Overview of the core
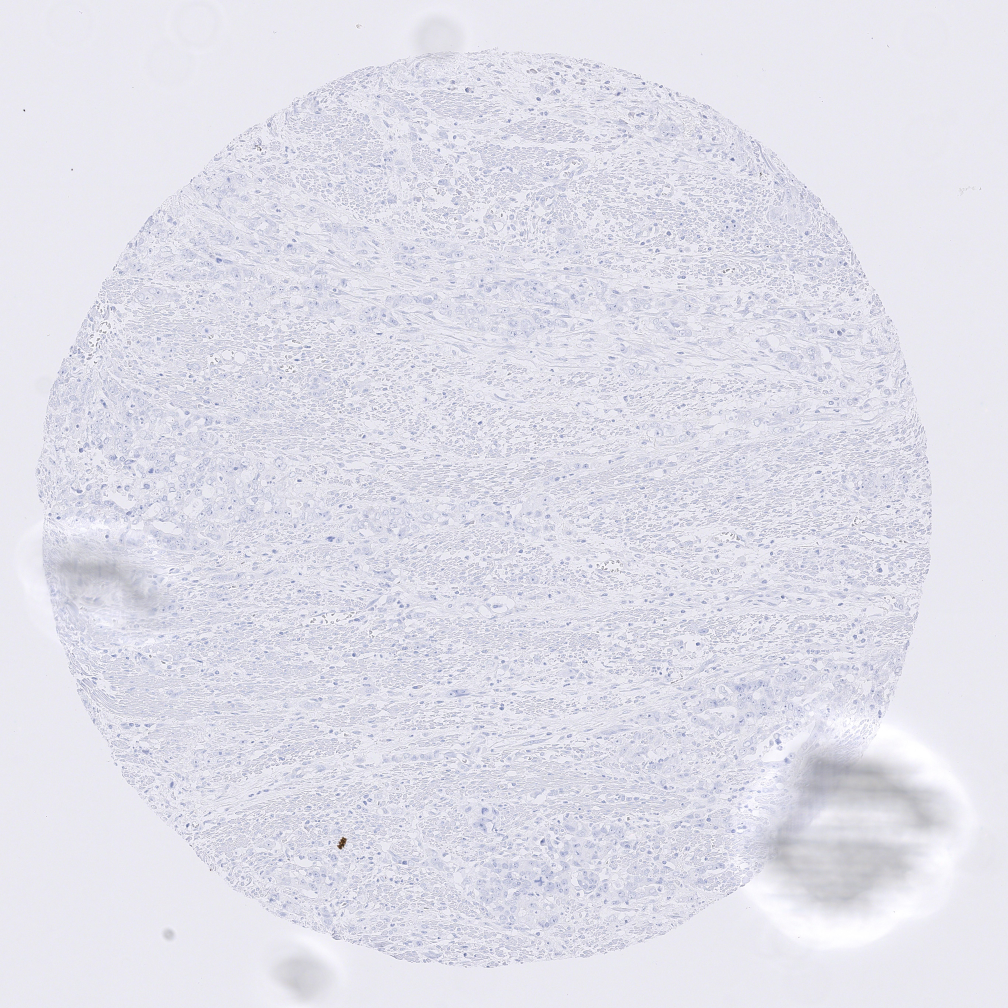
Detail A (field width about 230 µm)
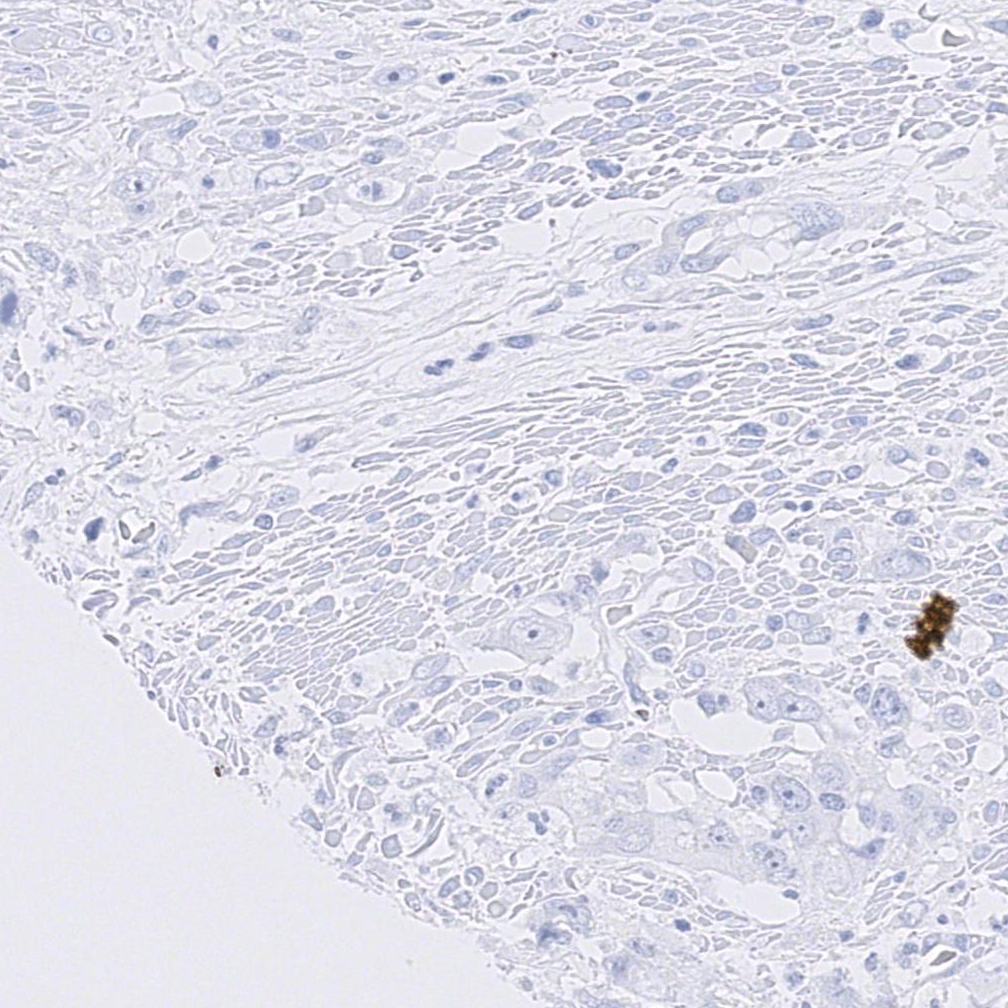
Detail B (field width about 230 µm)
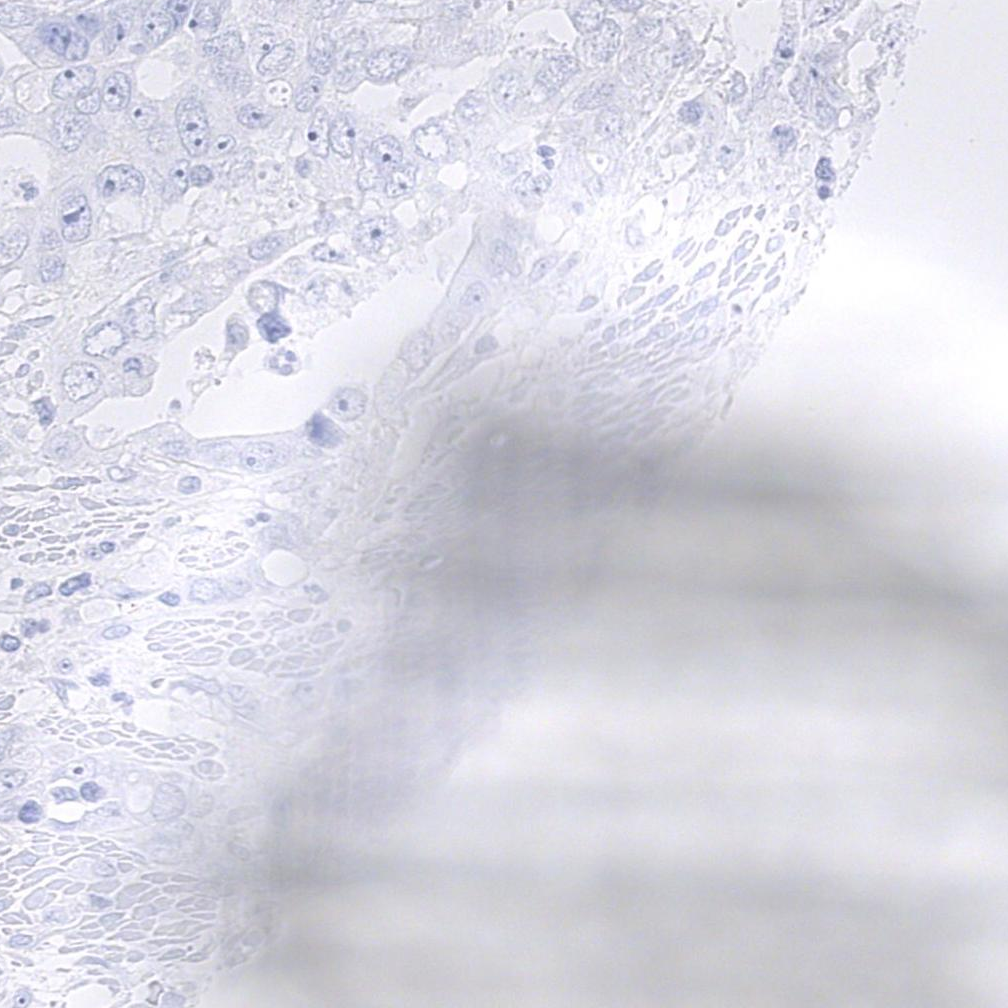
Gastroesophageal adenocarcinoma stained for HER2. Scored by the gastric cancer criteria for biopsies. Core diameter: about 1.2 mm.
IHC score: 0
Interpretation: negative